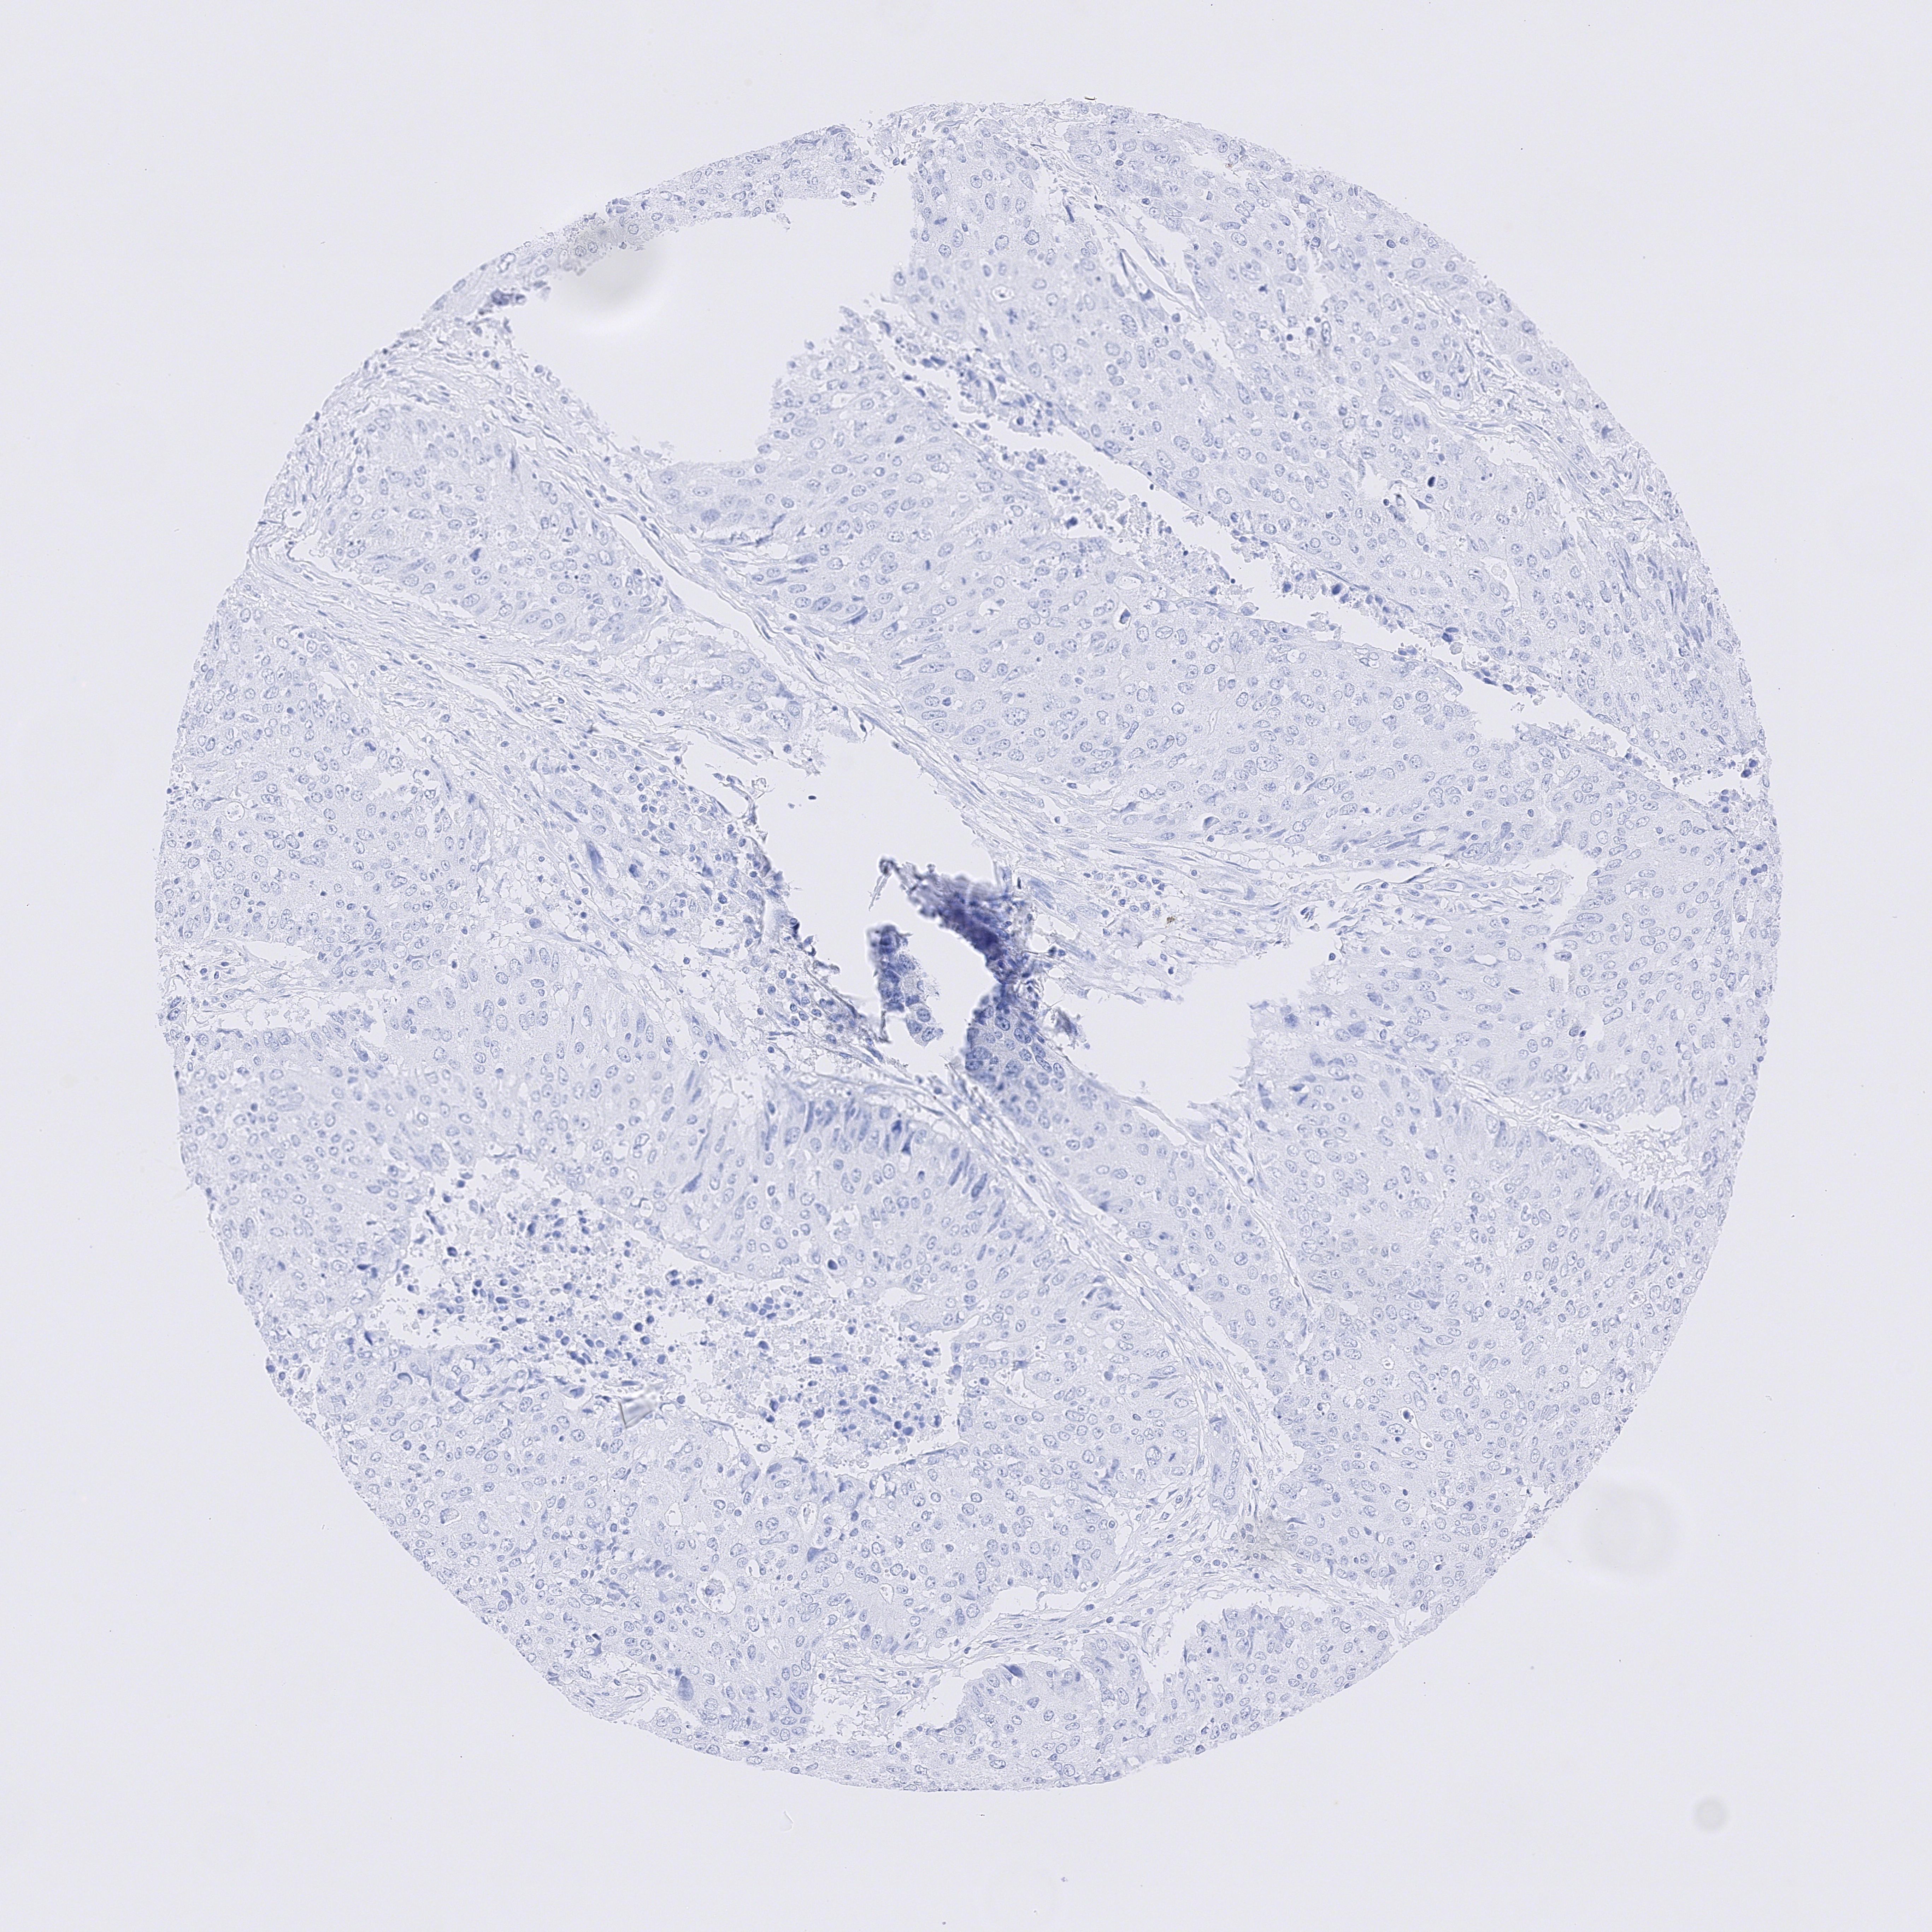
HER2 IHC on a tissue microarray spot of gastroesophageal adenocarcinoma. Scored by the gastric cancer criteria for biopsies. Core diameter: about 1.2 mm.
HER2 IHC score: 0
Interpretation: negative